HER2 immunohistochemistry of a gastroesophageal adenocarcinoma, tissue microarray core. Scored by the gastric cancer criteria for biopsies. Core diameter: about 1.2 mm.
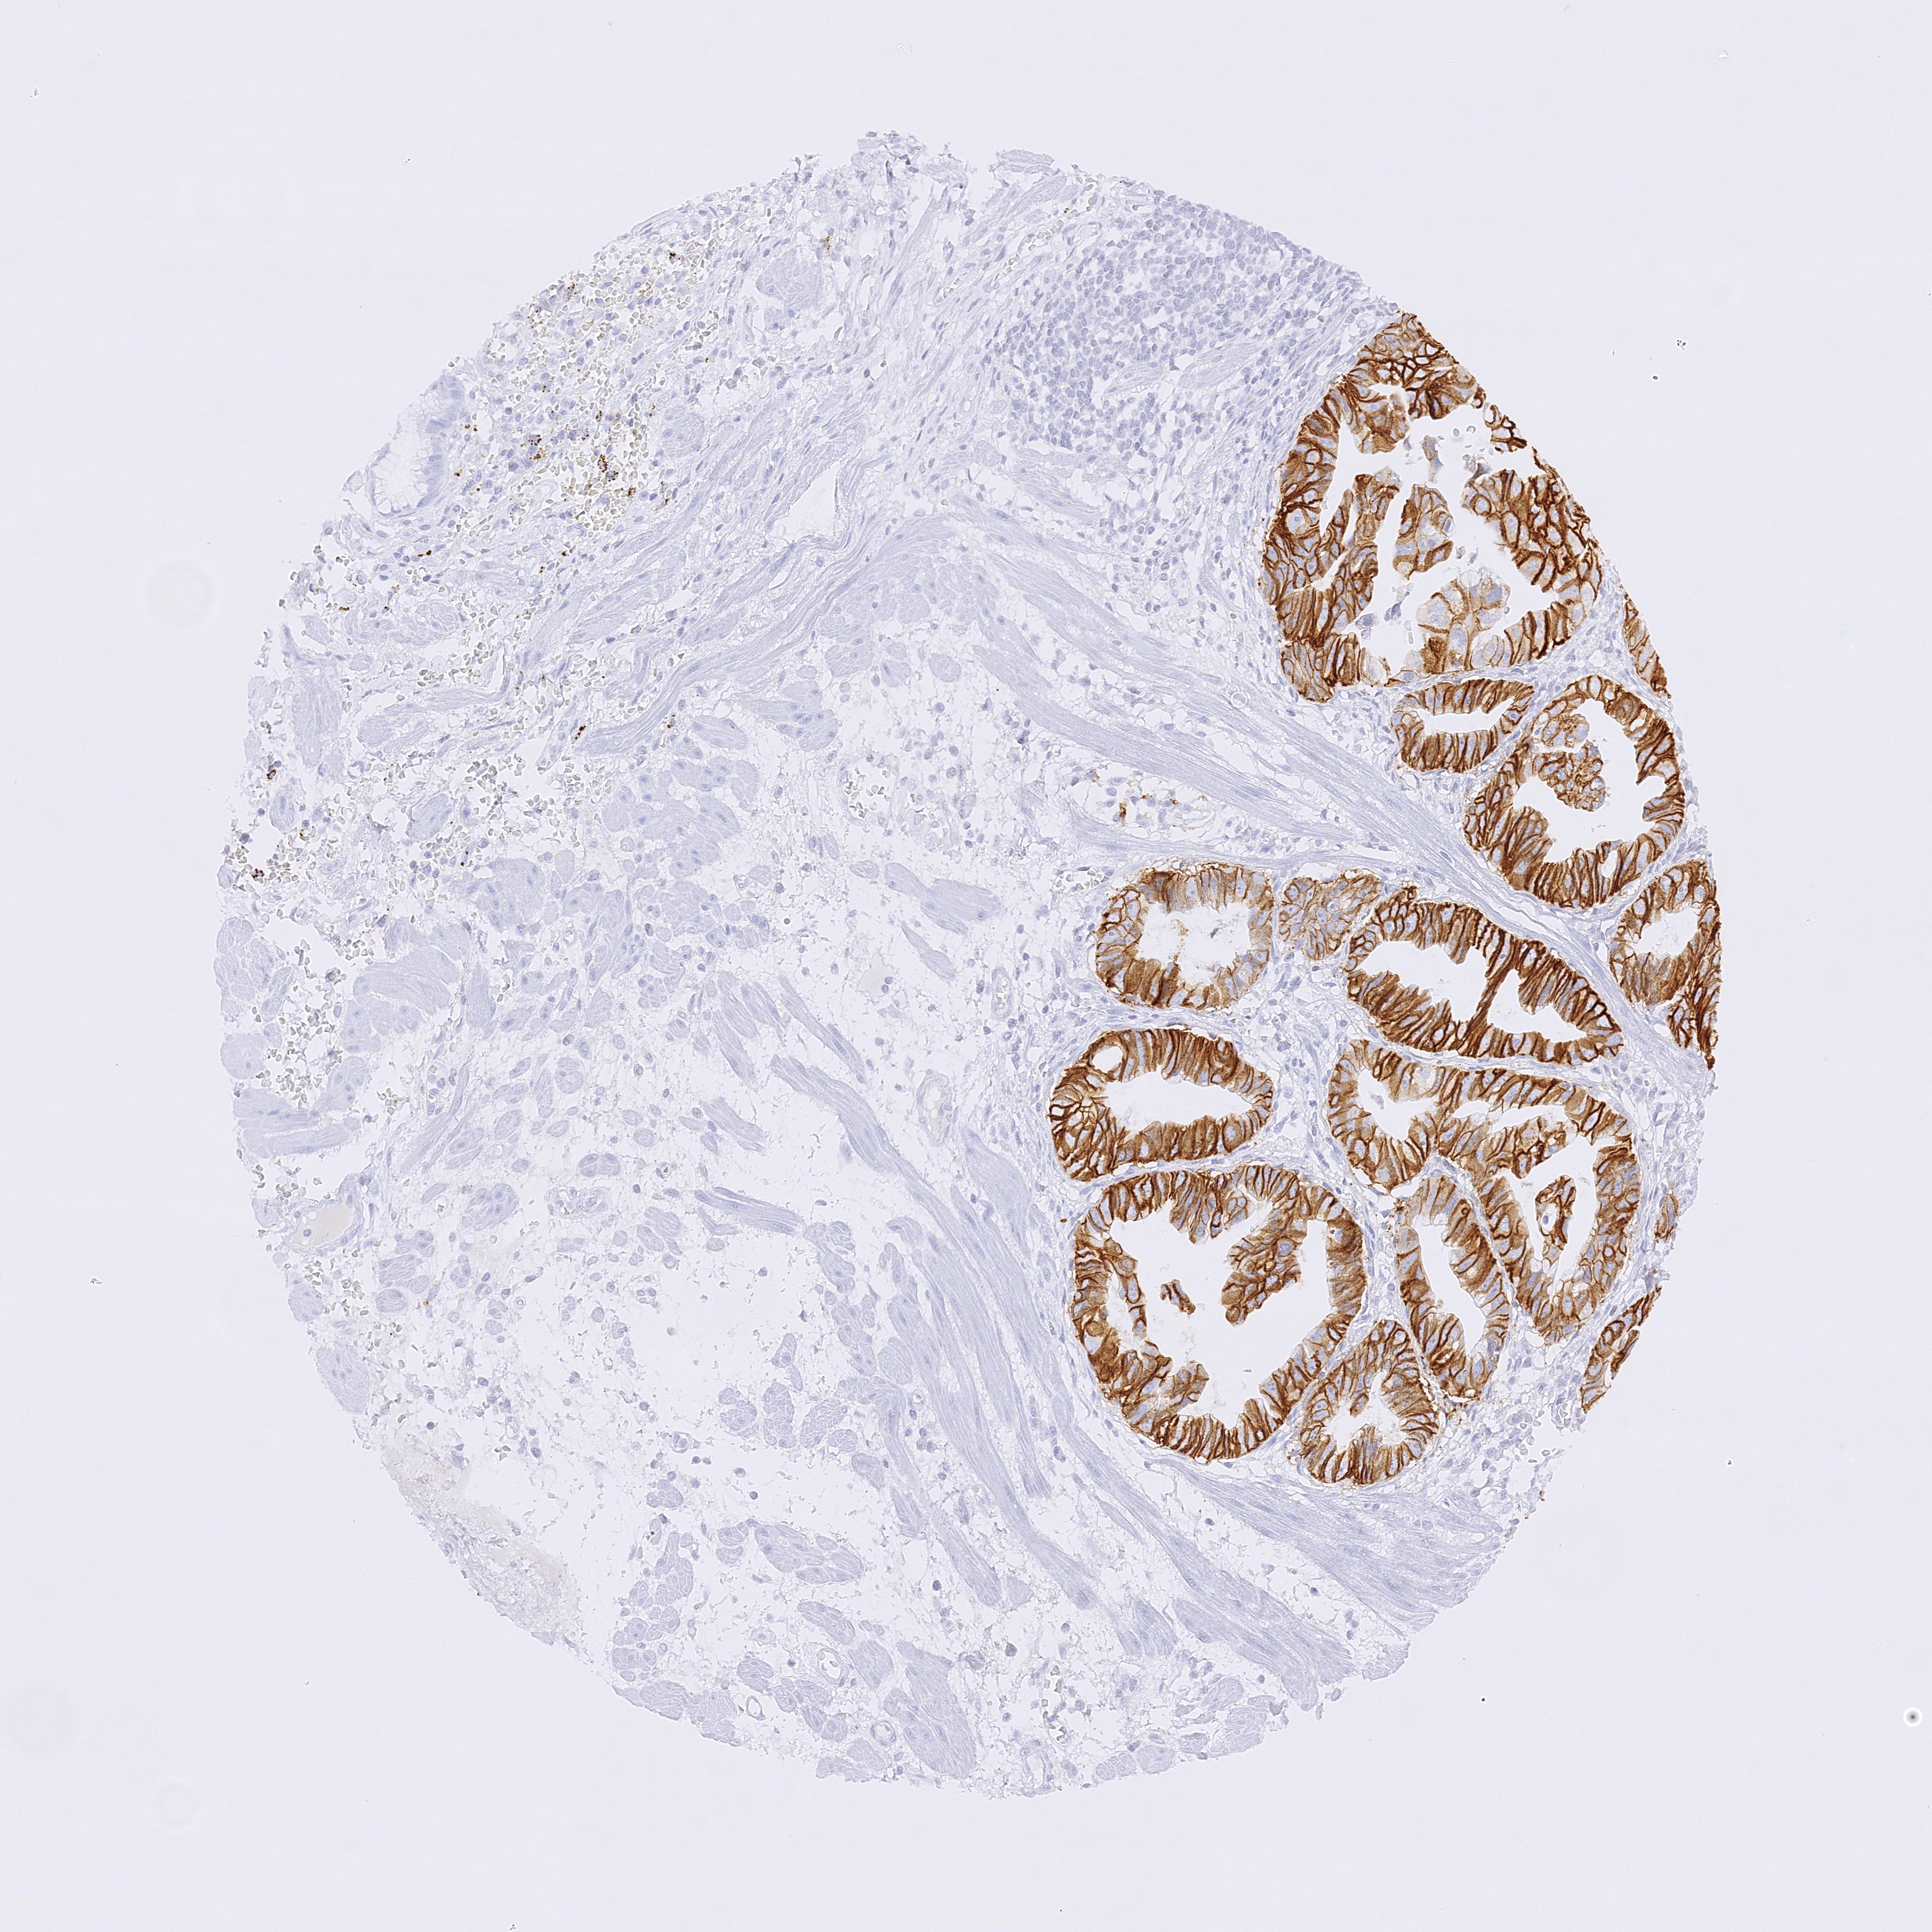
IHC score: 3+
Interpretation: positive